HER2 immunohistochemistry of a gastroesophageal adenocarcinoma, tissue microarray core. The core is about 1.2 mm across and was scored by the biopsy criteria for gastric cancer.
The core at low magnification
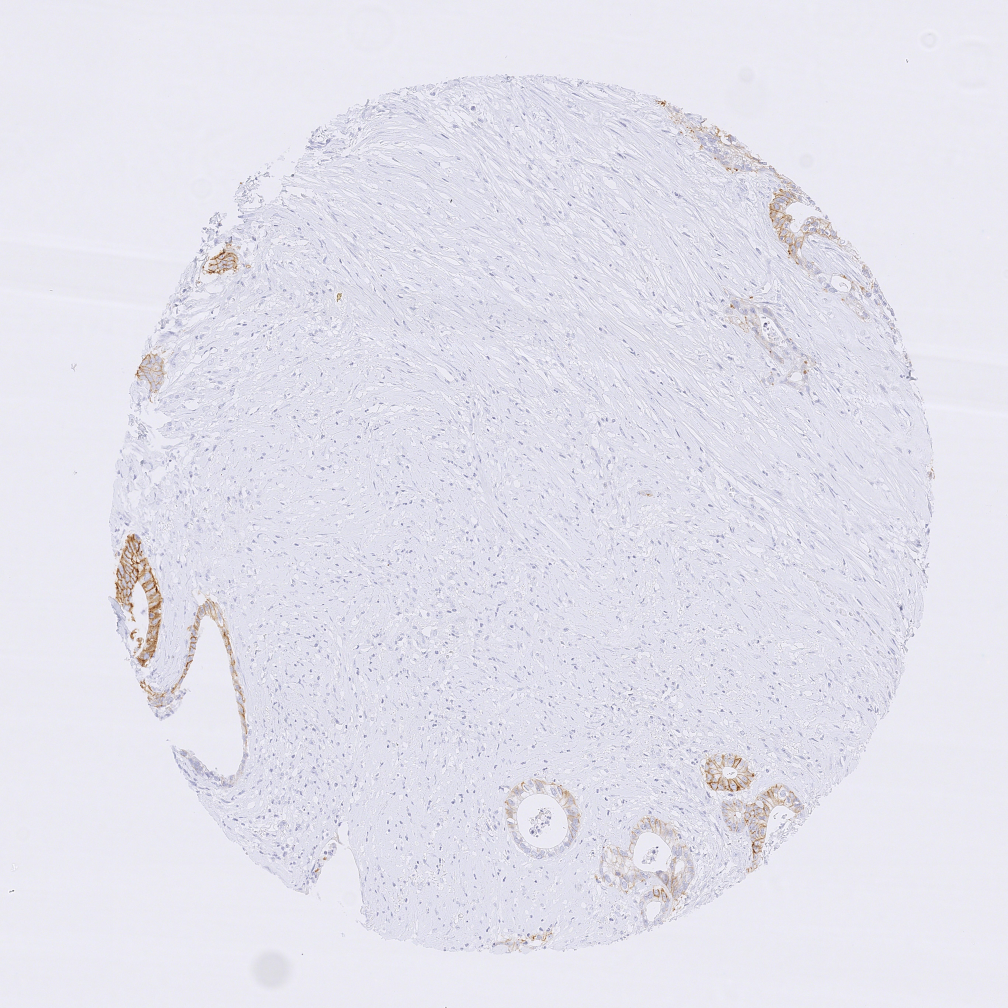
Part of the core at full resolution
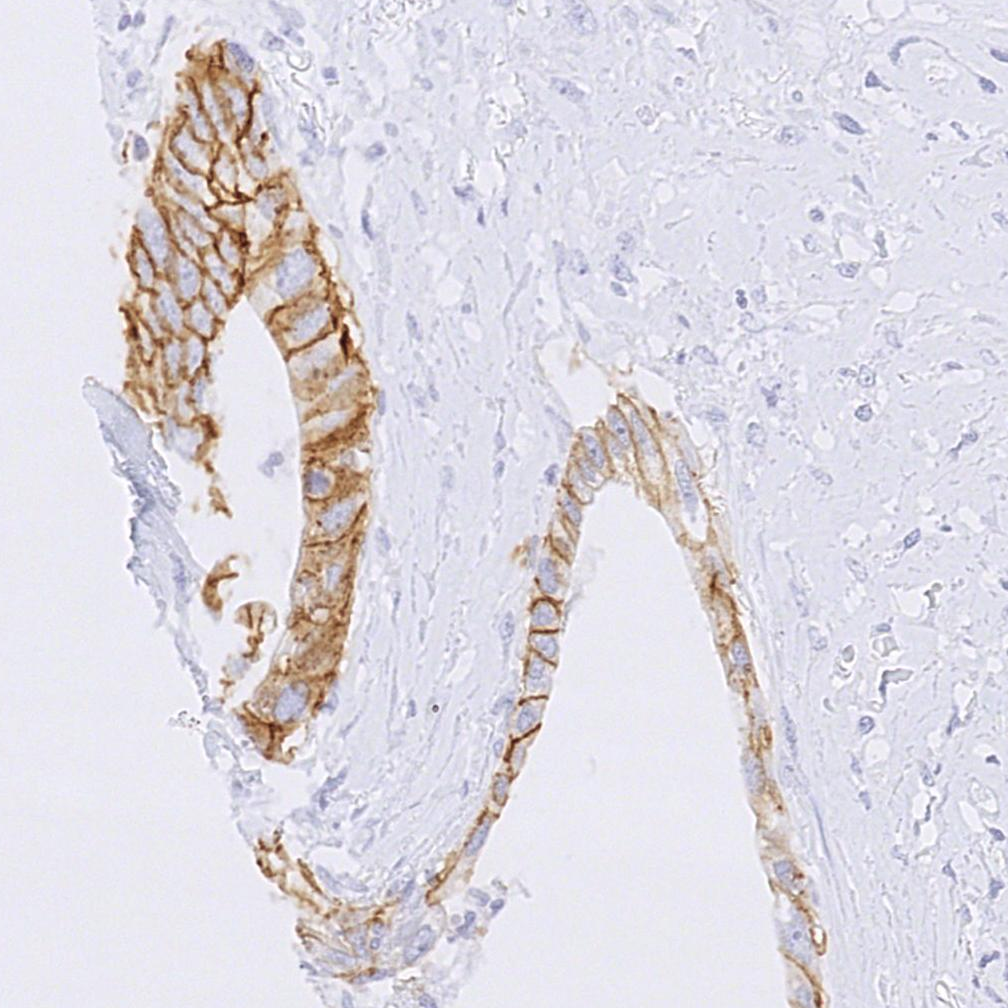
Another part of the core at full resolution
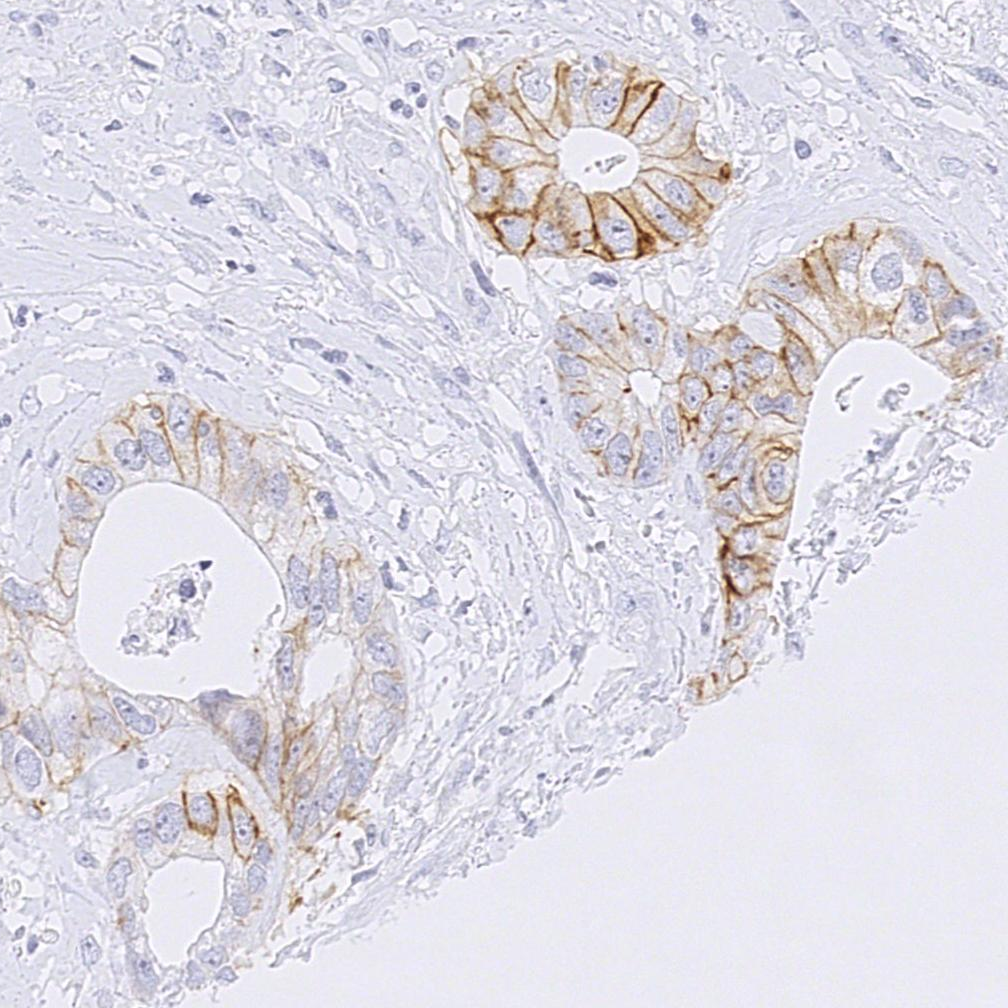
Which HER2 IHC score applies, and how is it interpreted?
HER2 IHC score: 3+, positive. This score means a cluster of 5 or more tumor cells with strong membrane staining, complete, basolateral or lateral.